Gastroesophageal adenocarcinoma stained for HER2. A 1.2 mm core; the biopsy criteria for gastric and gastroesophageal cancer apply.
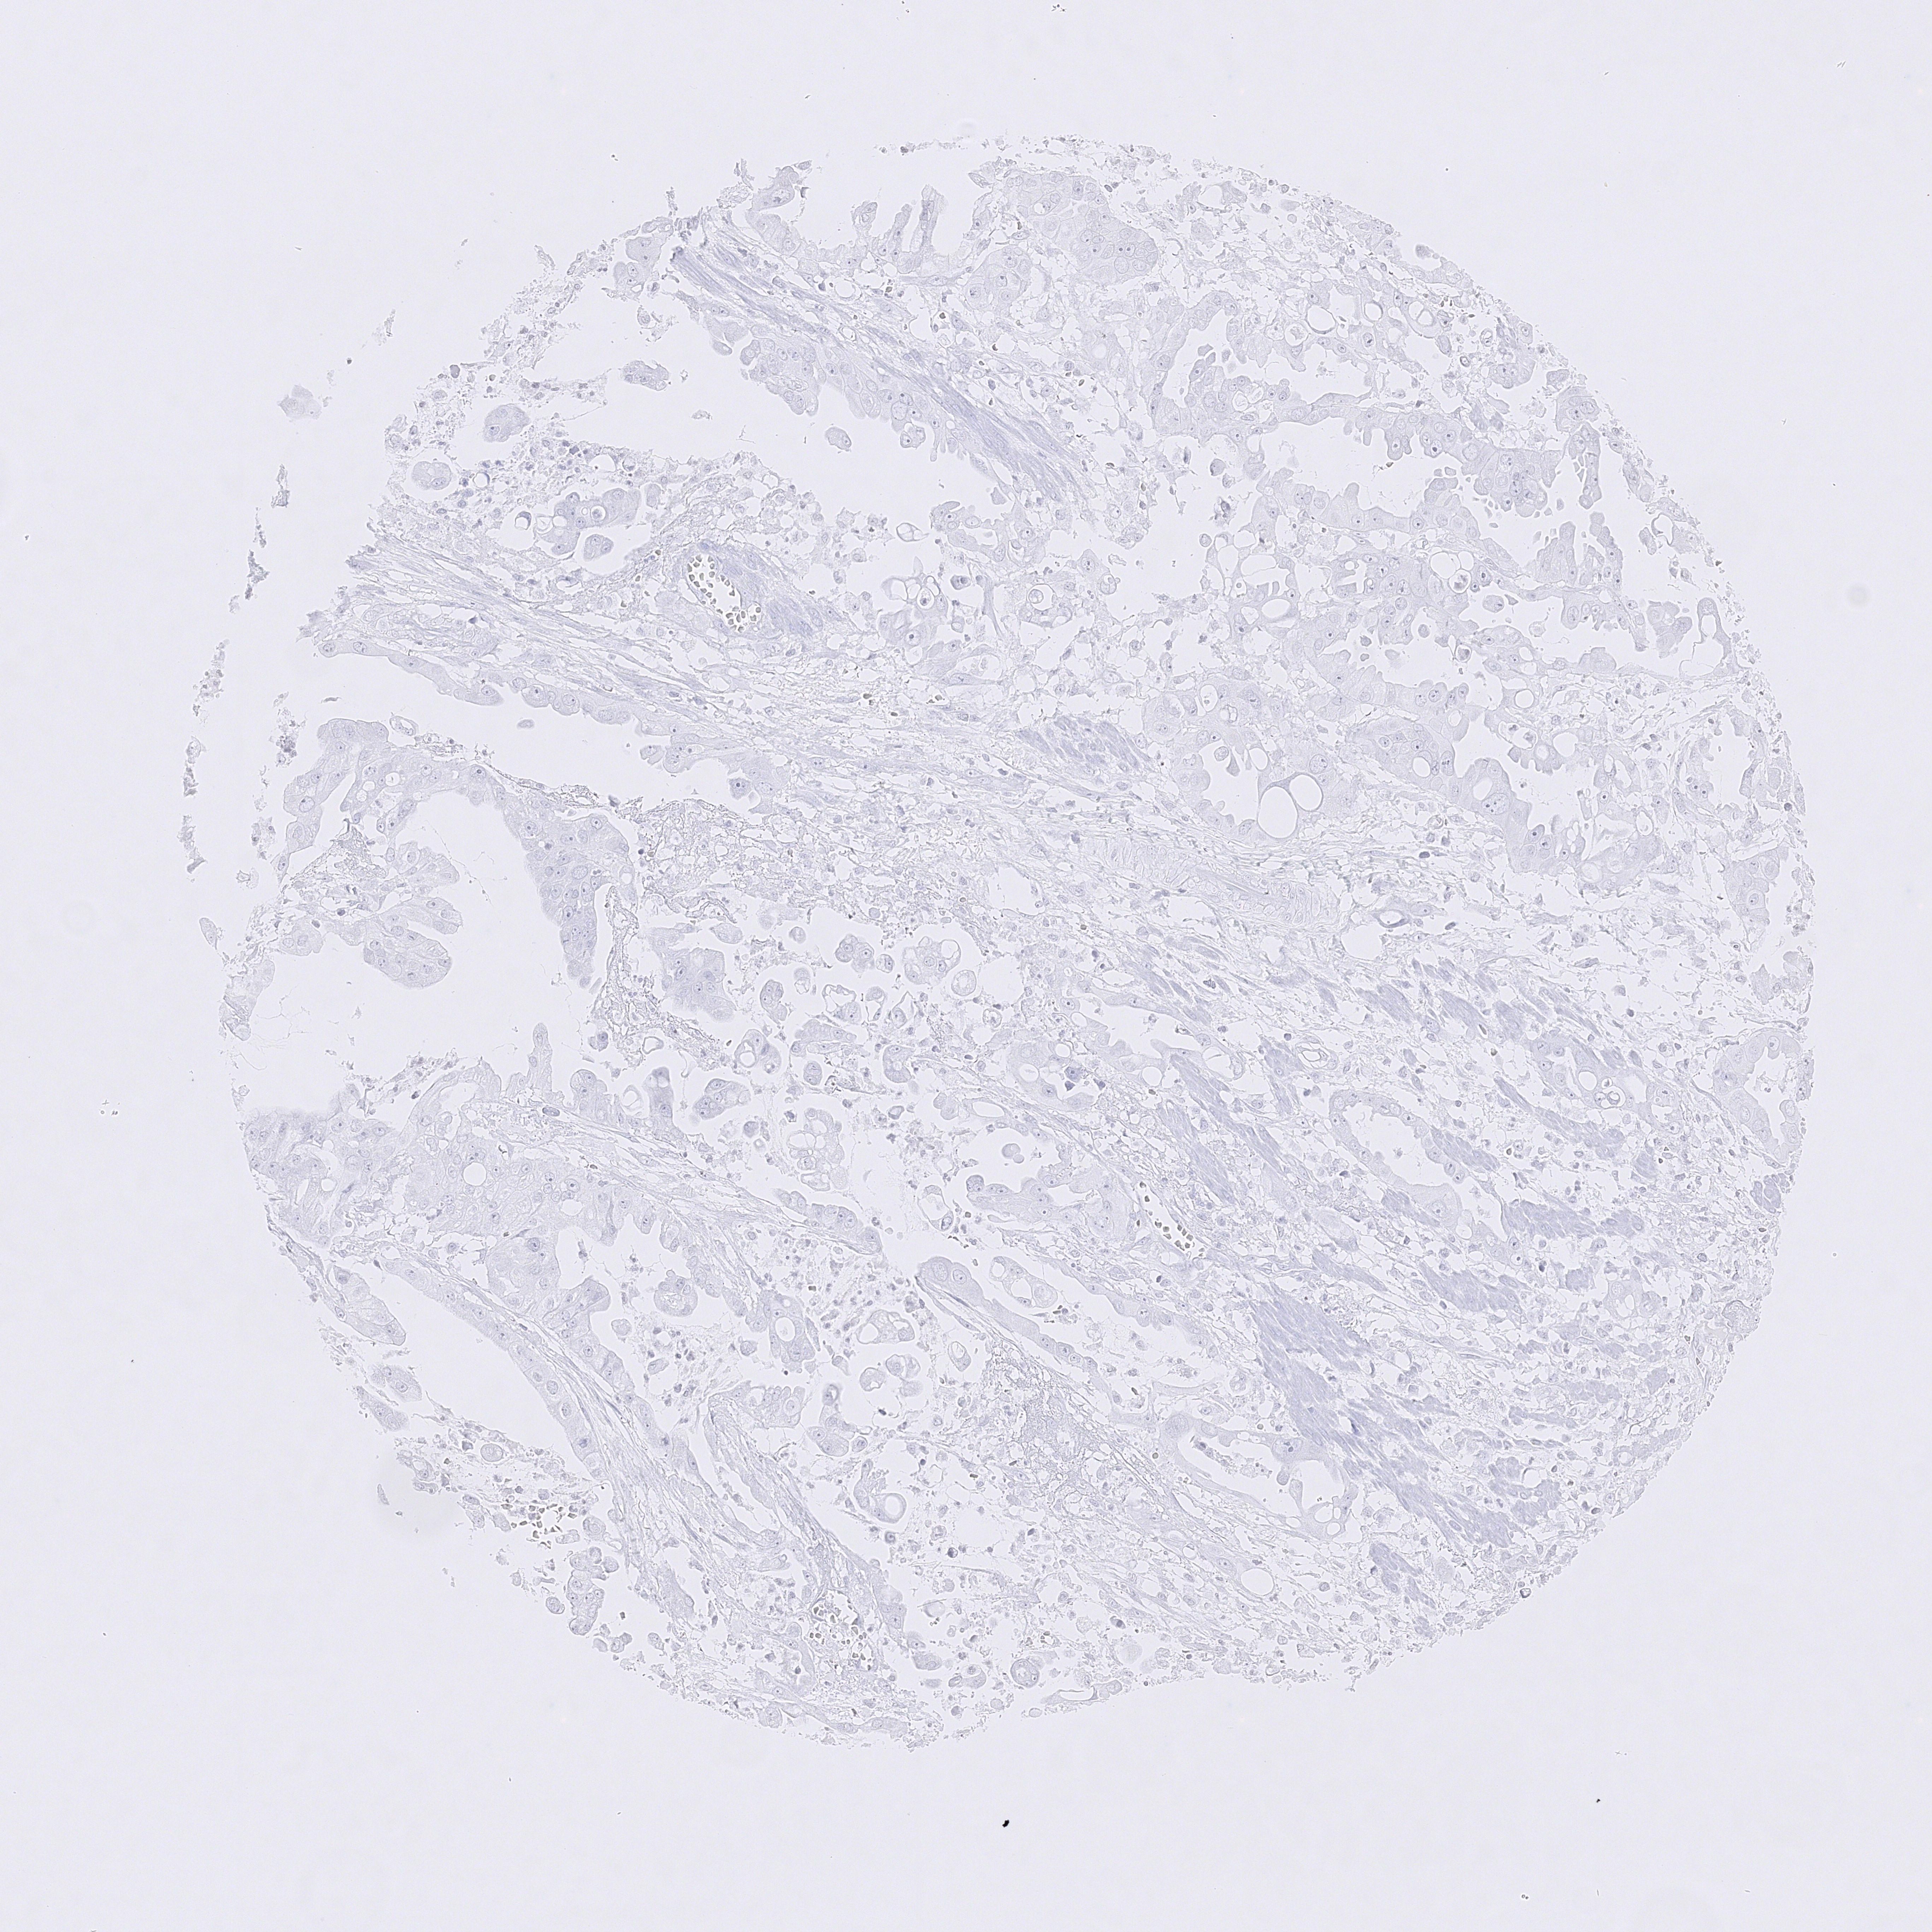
HER2 score: 0
Interpretation: negative